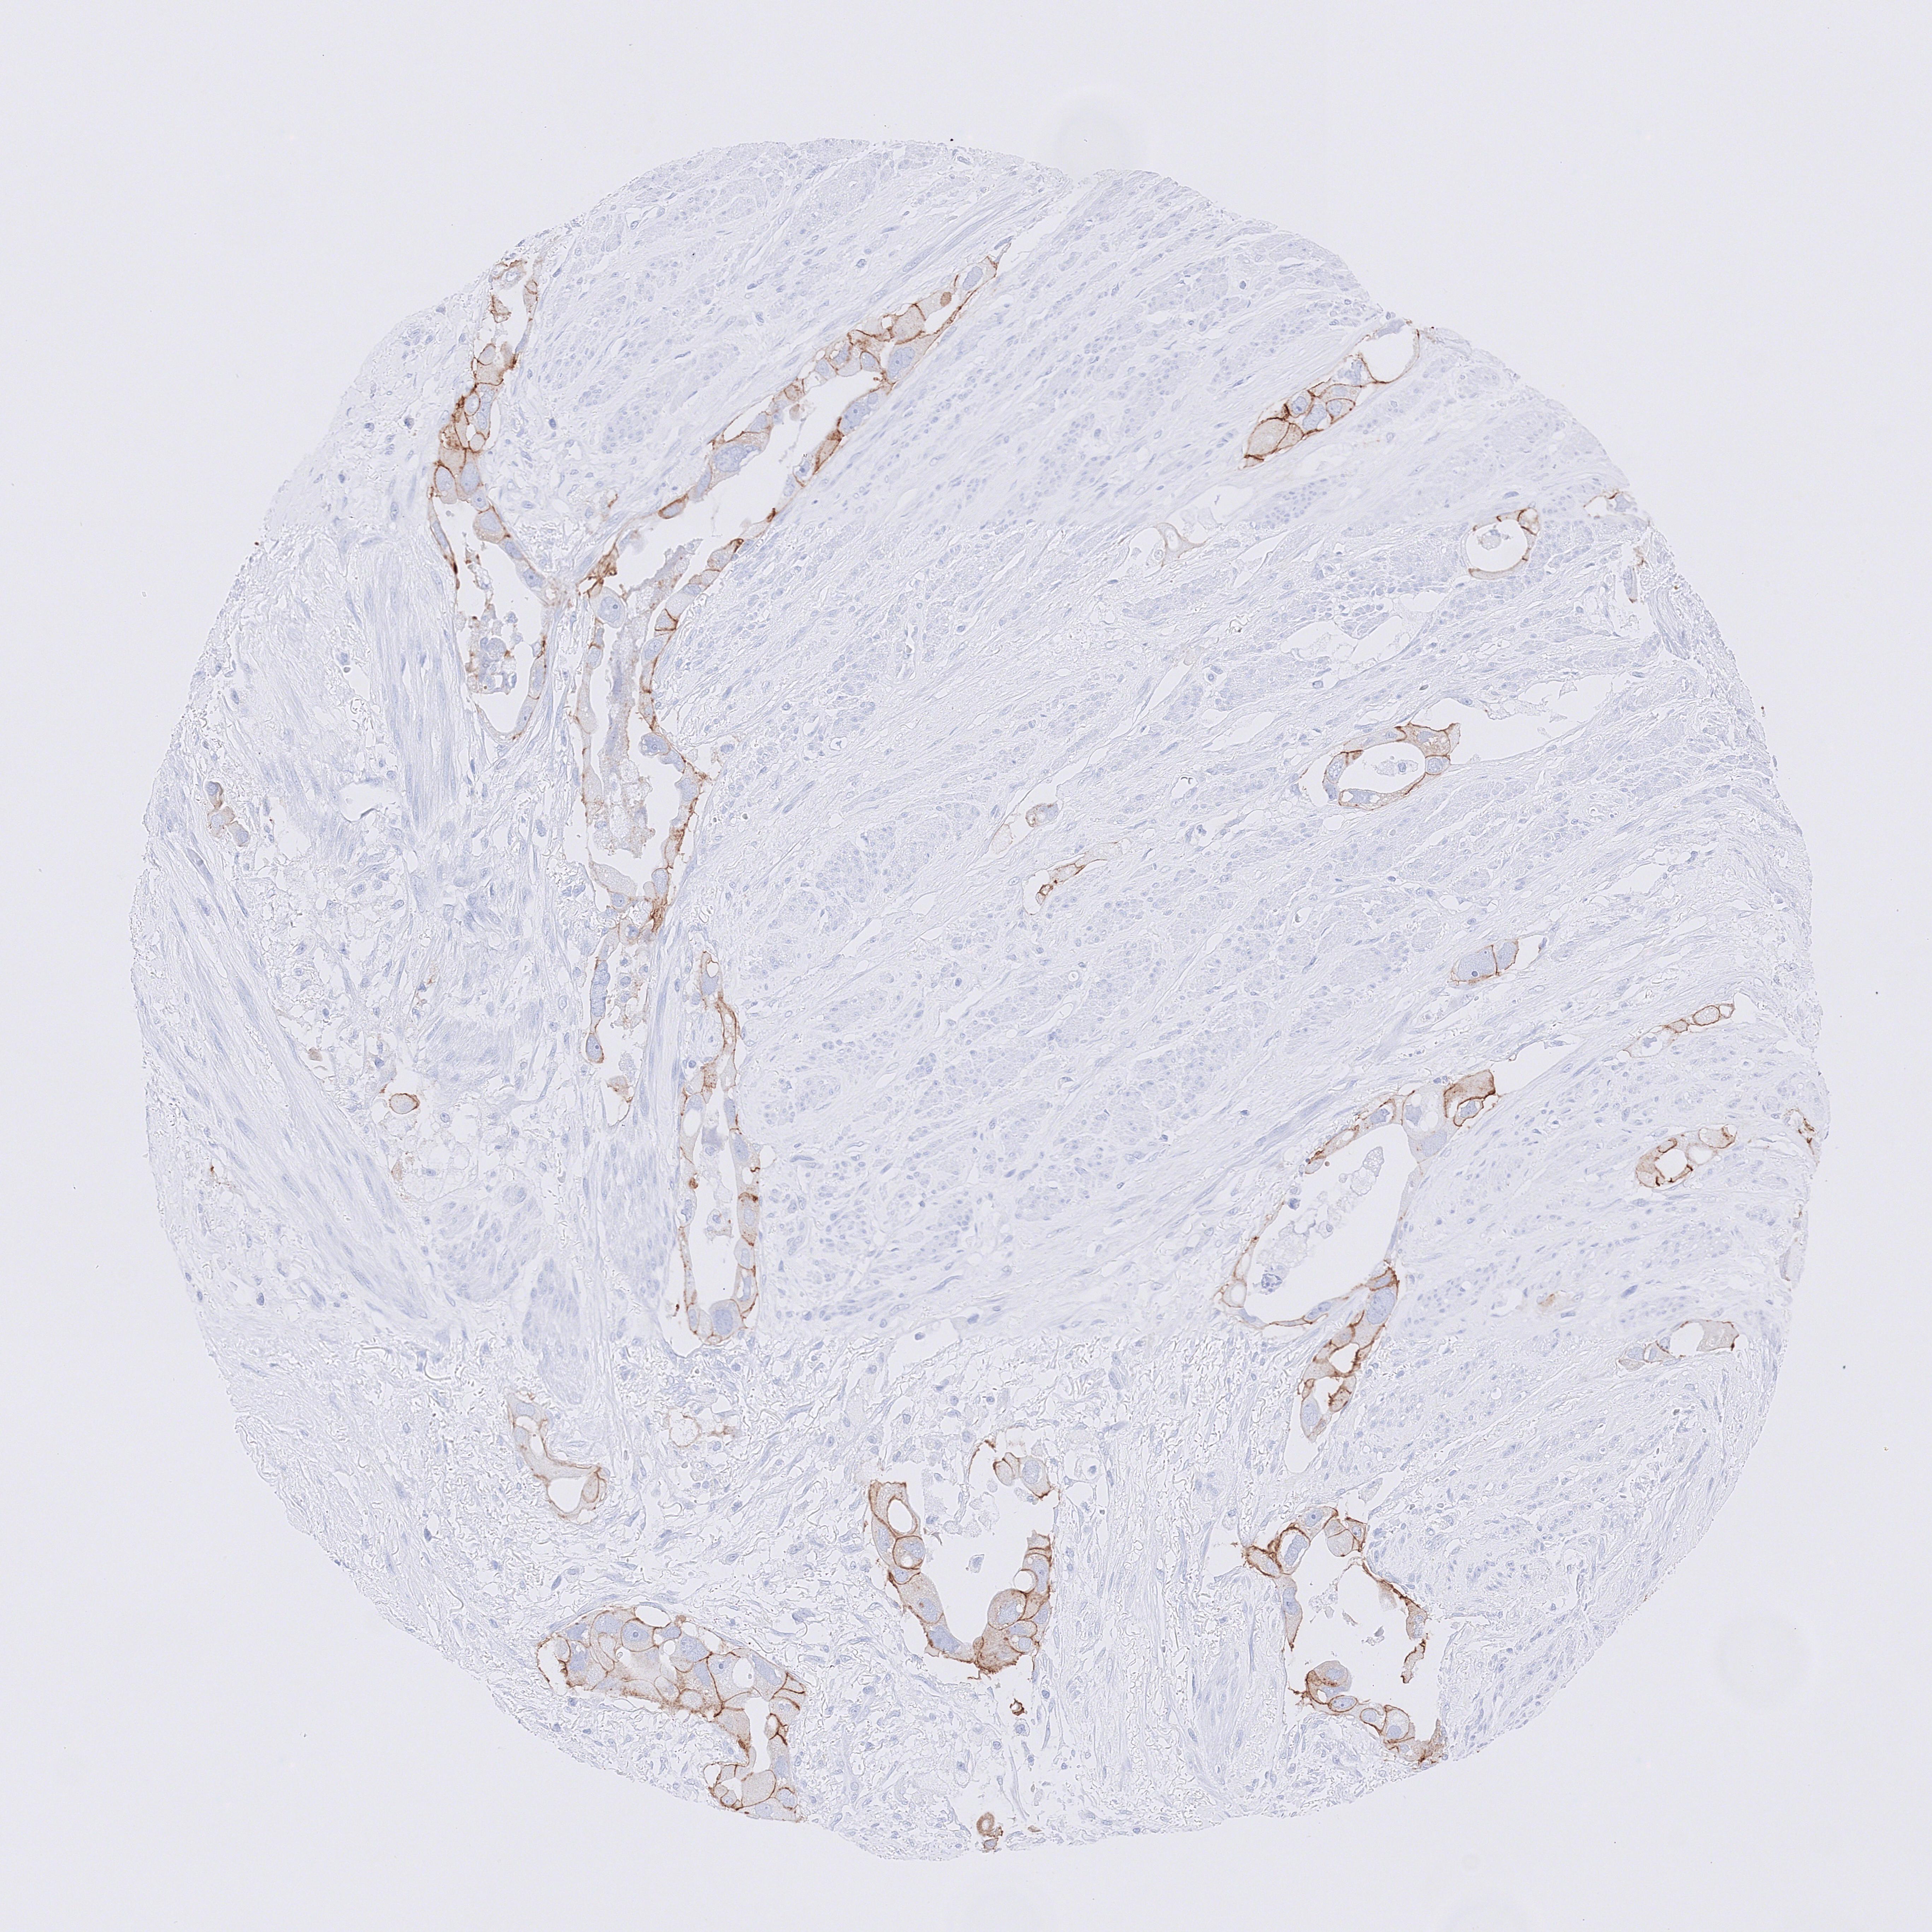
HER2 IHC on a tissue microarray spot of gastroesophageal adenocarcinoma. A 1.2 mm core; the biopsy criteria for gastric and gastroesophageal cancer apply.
{"her2_ihc_score": "3+", "interpretation": "positive"}